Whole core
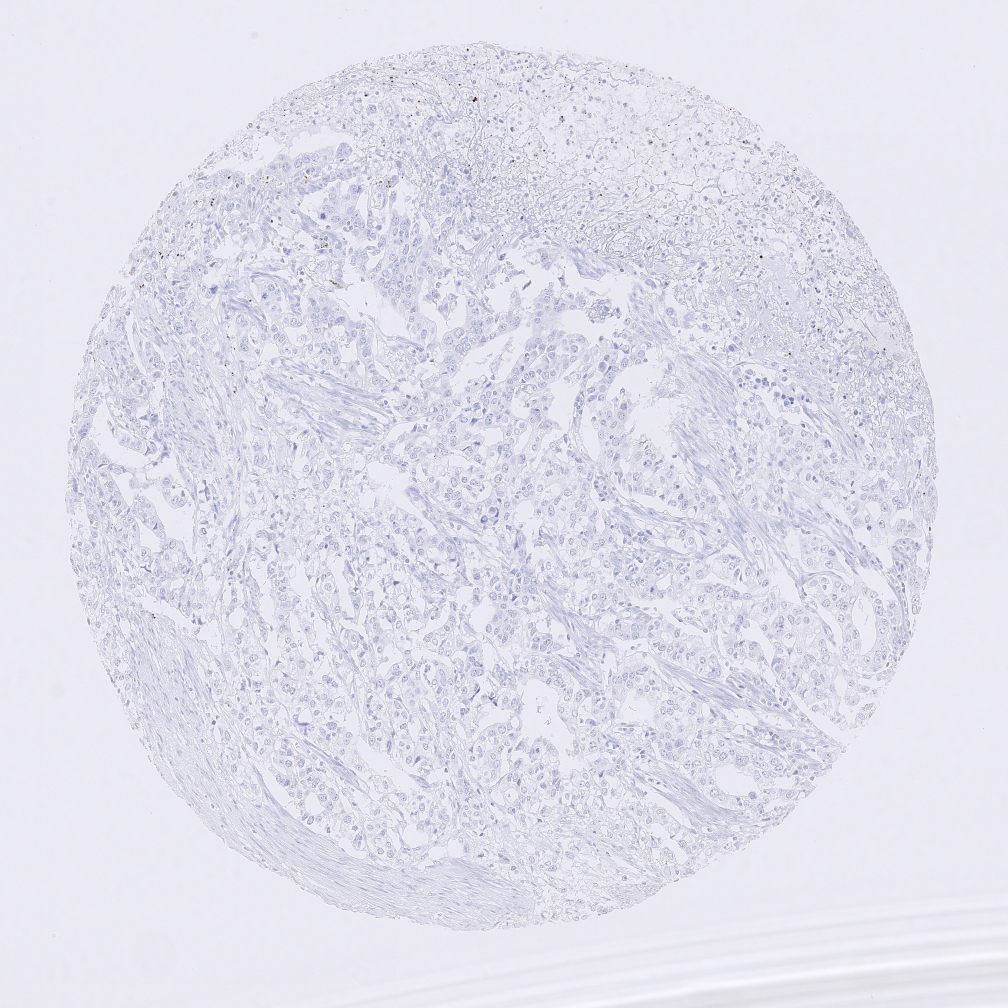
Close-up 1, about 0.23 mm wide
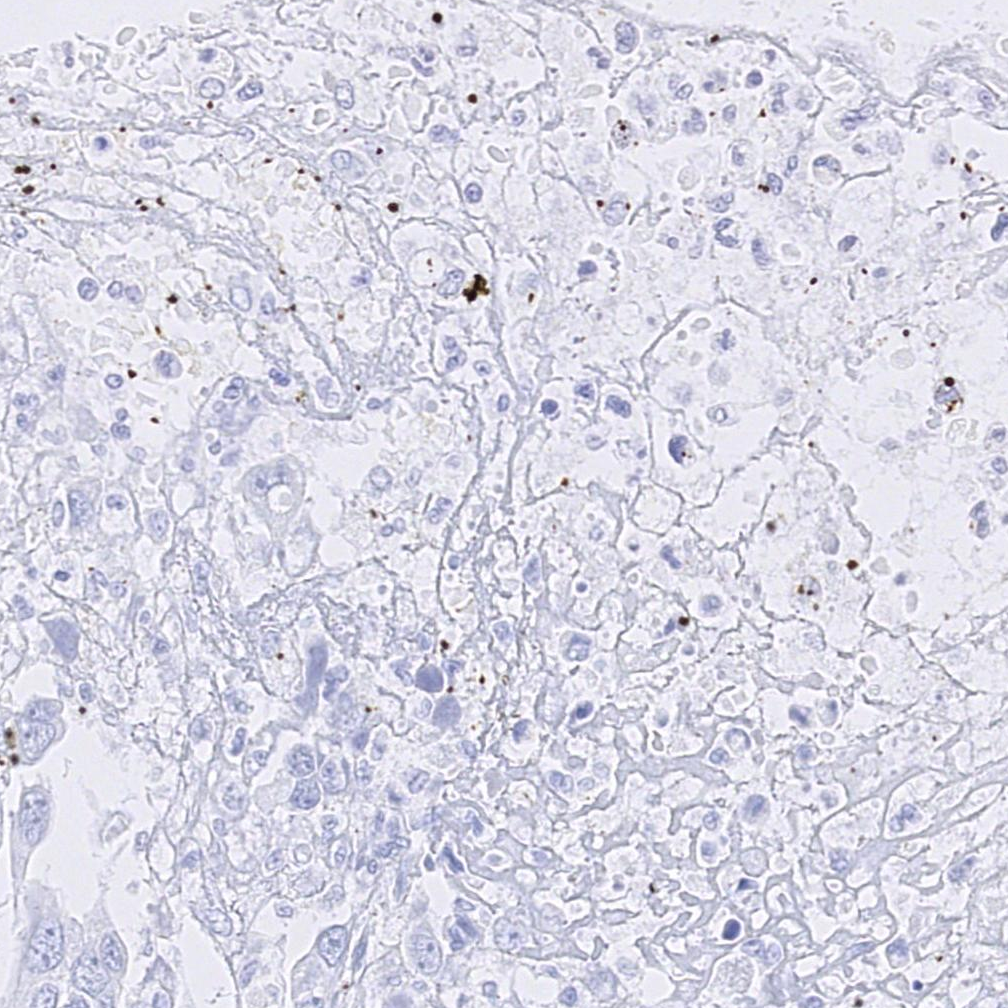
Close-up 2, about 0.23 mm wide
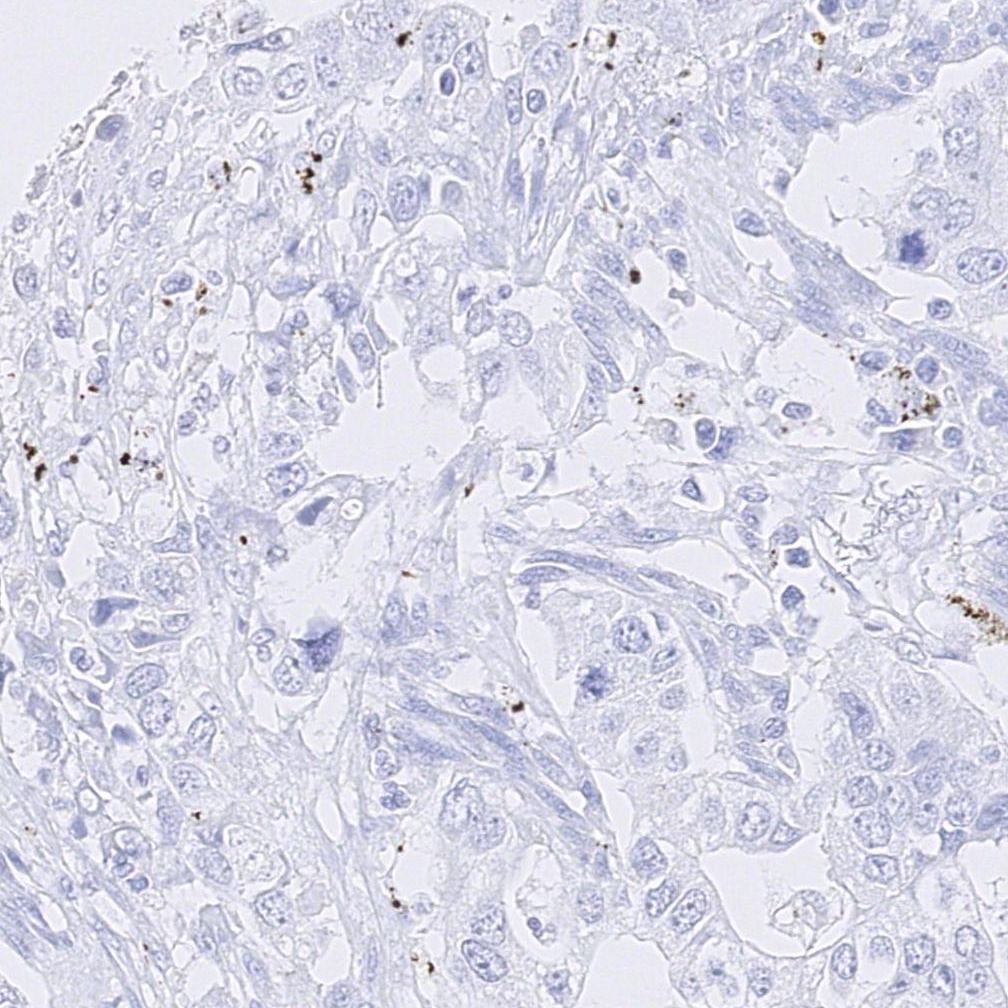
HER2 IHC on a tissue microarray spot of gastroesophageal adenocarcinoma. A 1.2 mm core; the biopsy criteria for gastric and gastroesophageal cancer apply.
IHC score: 0
Interpretation: negative